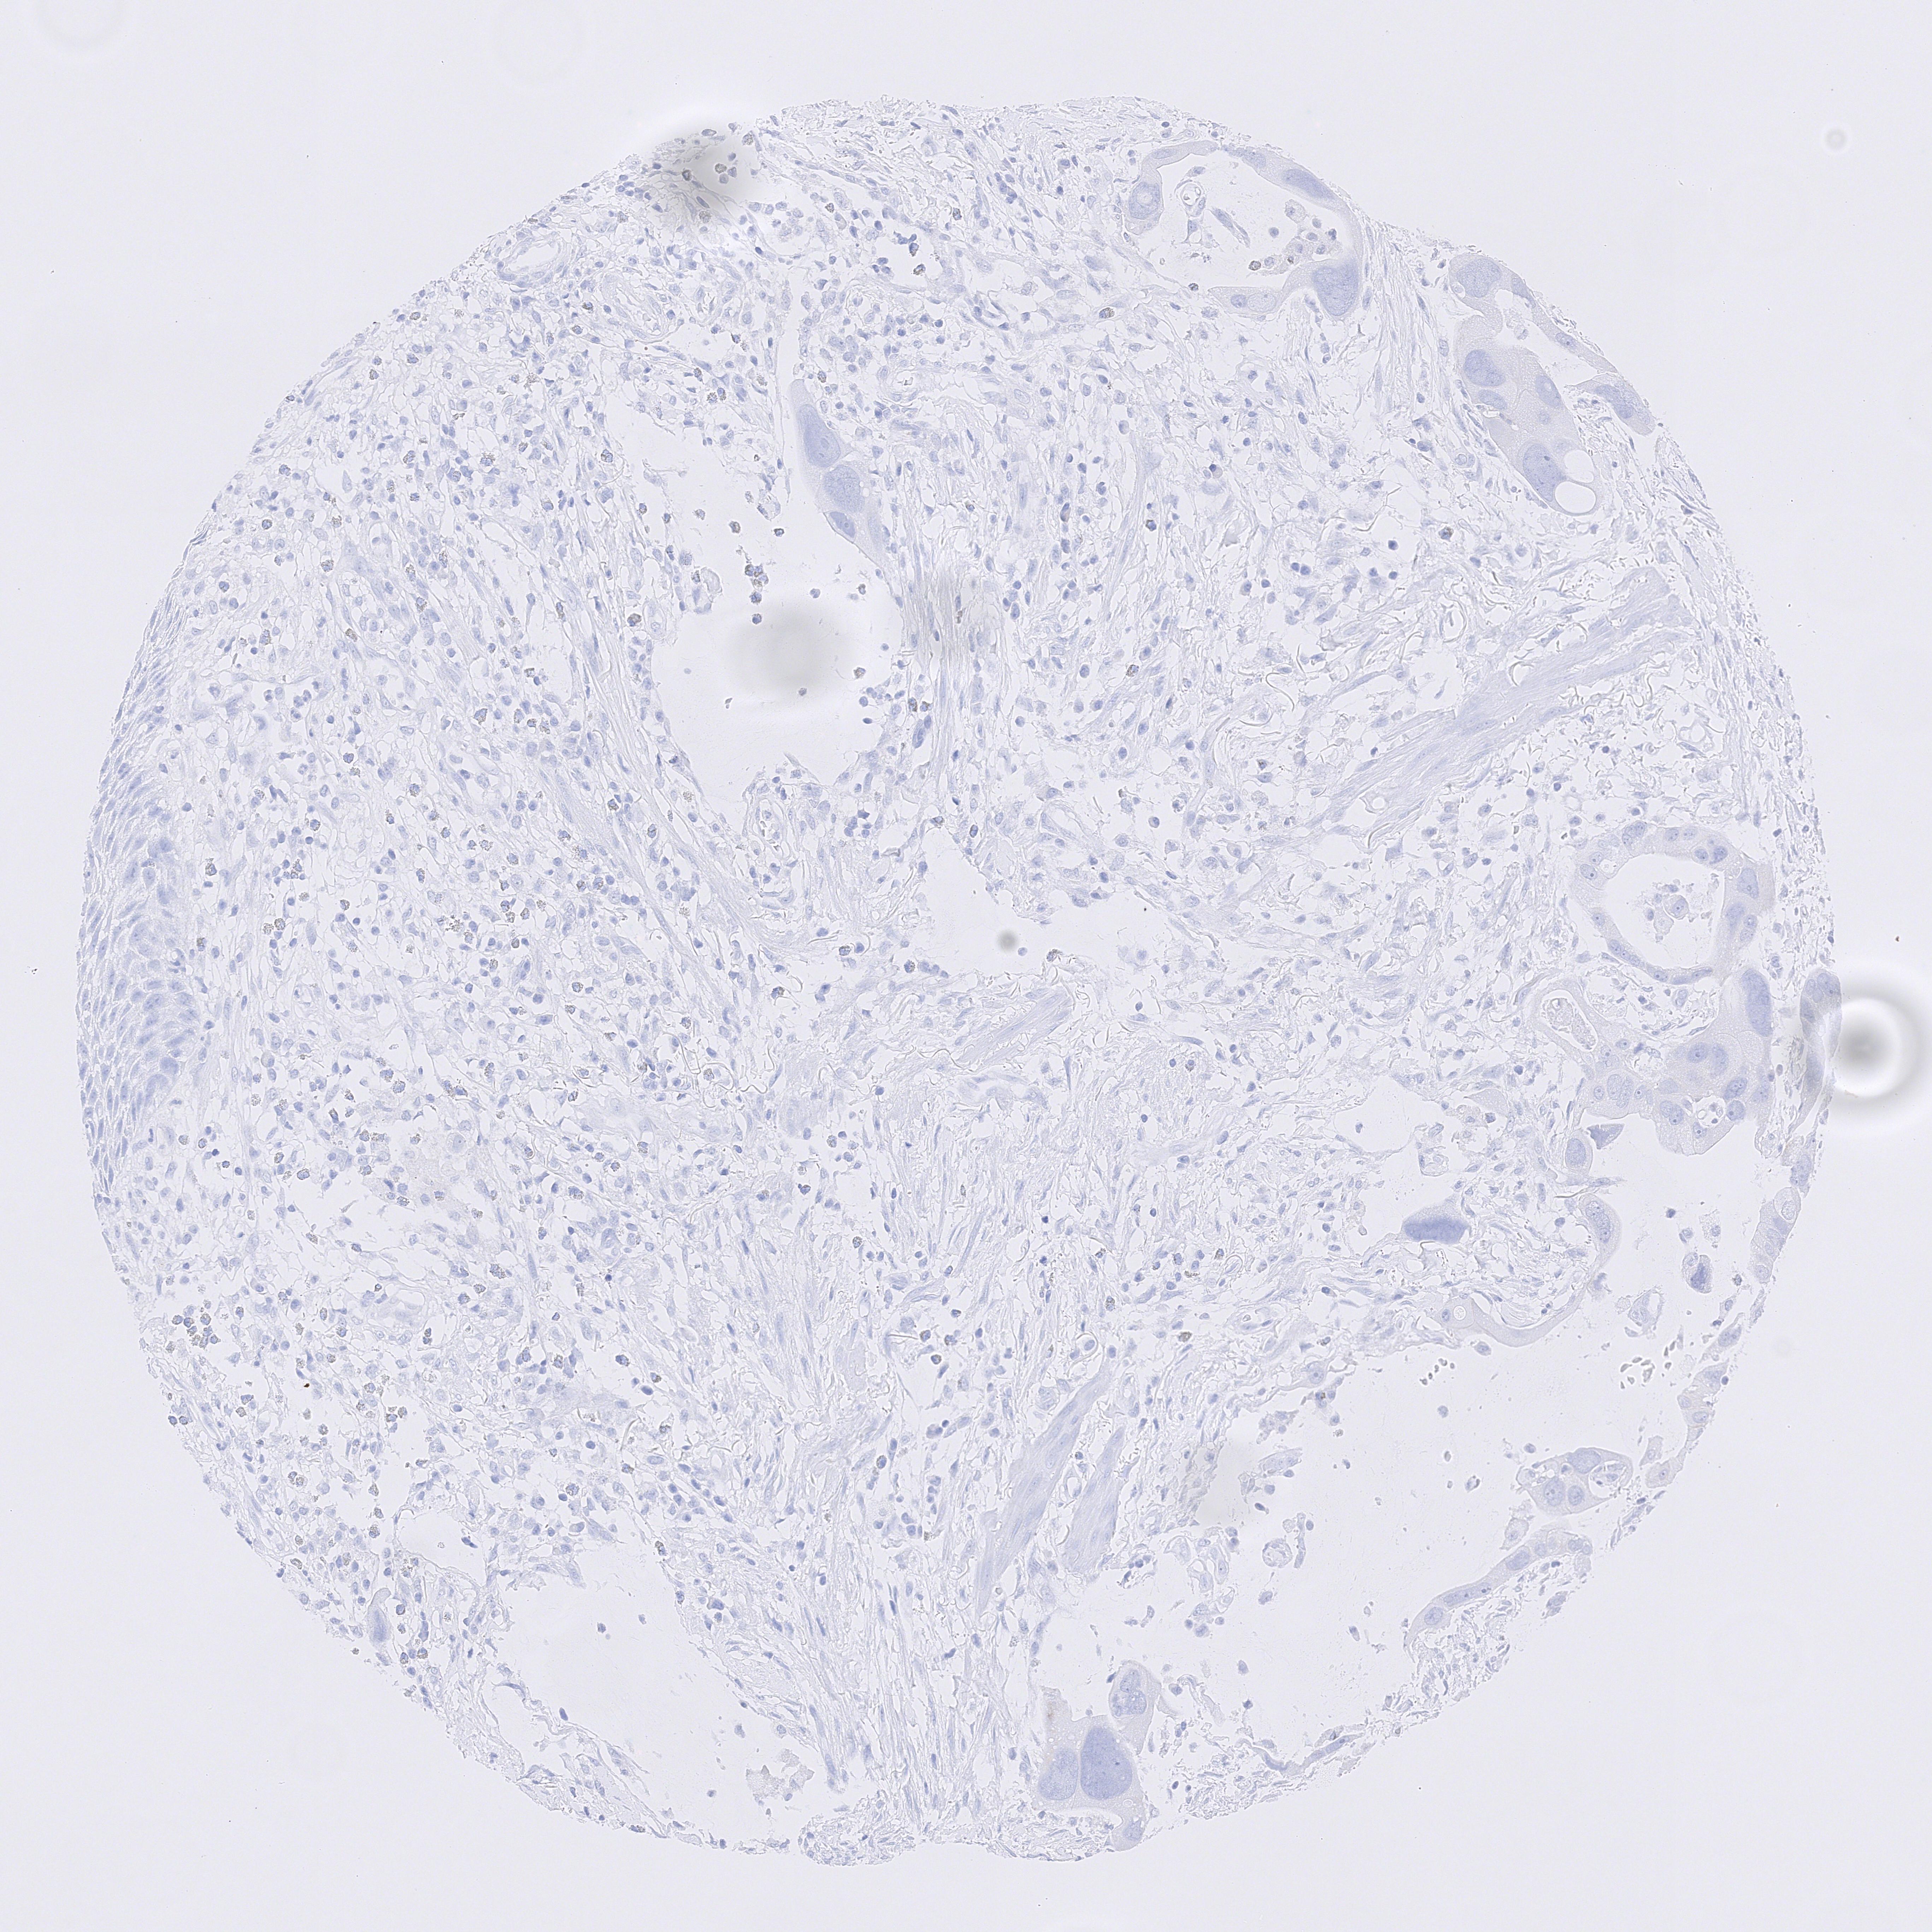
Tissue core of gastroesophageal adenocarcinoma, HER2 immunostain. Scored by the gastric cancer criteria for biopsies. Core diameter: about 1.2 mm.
IHC score: 0
Interpretation: negative